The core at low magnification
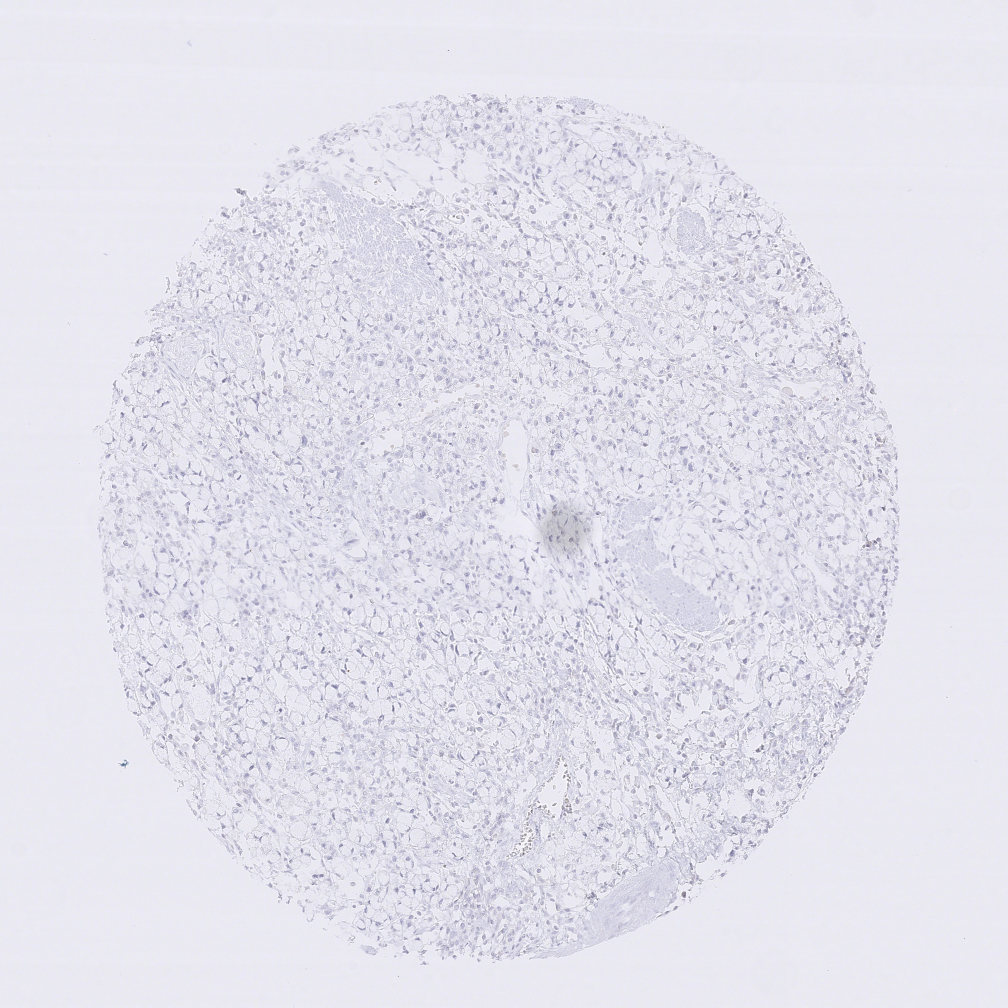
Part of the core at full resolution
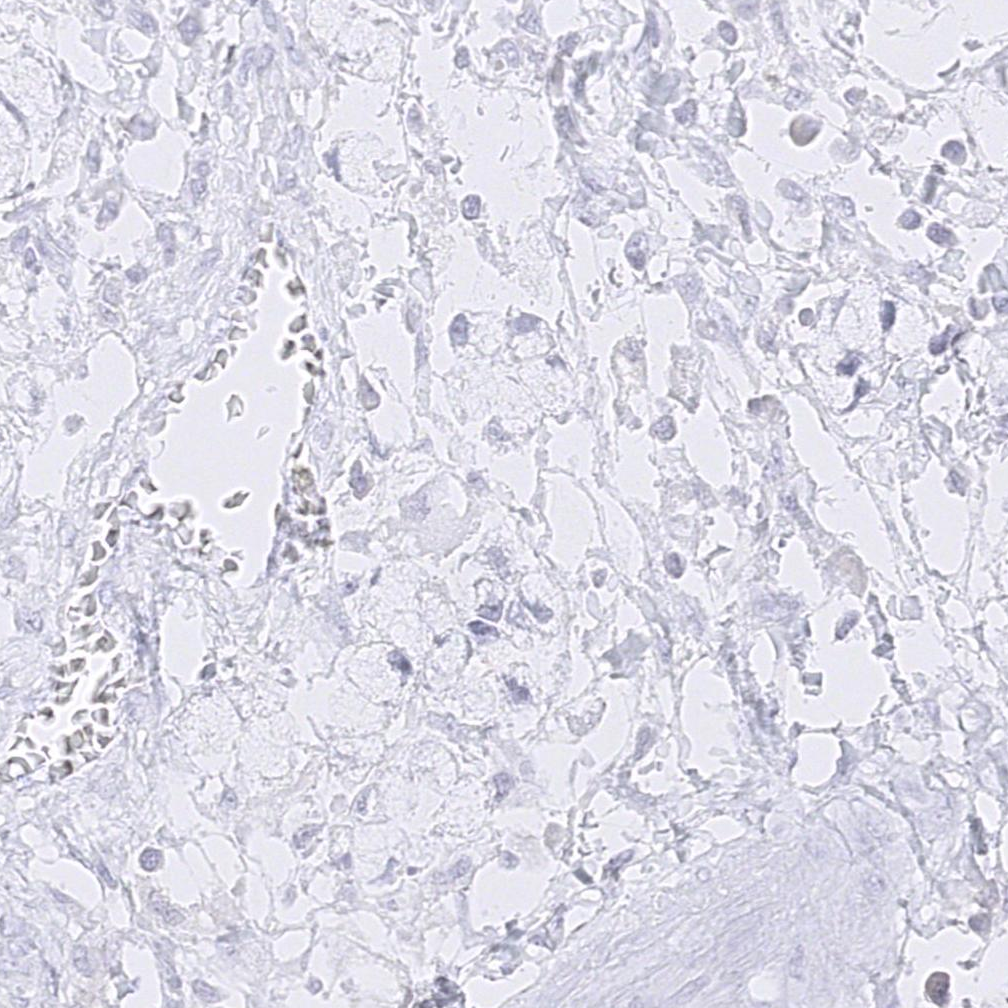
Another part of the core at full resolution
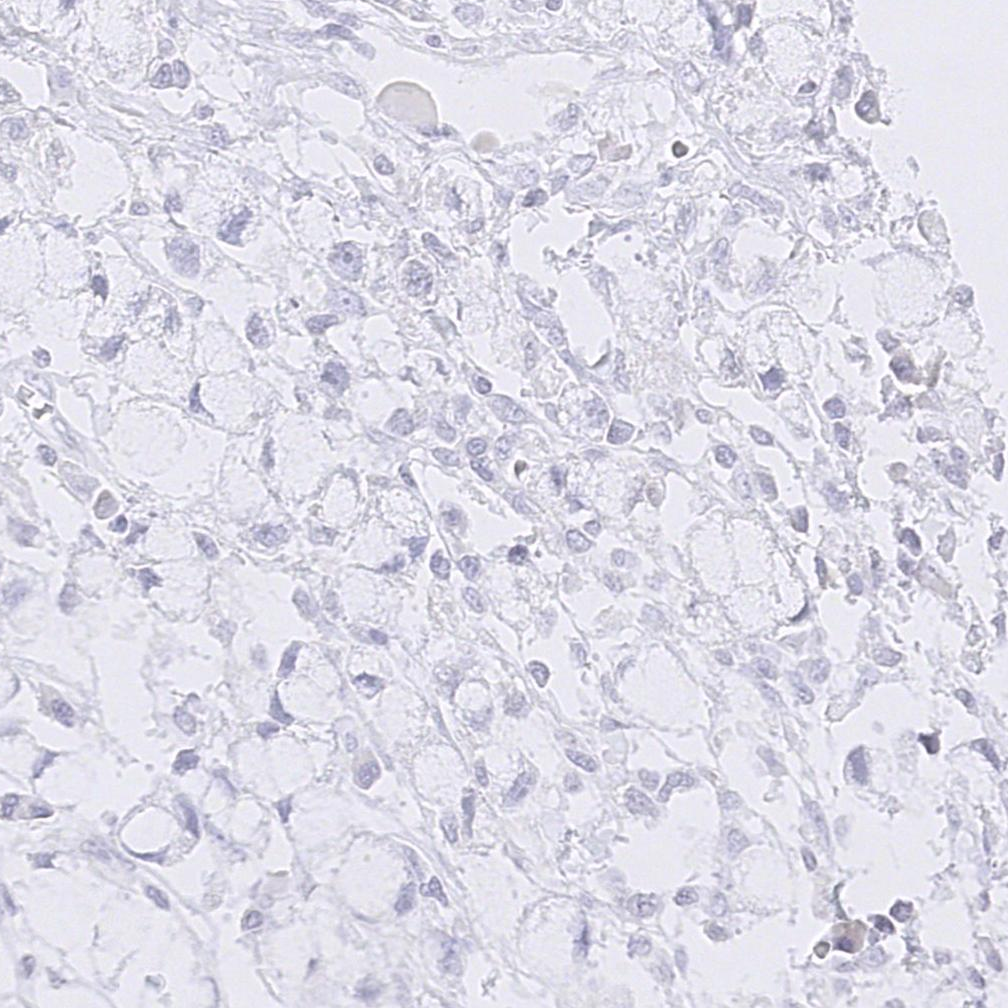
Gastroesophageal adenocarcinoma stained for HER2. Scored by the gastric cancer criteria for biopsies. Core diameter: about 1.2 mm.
Negative for HER2 by immunohistochemistry (score 0).